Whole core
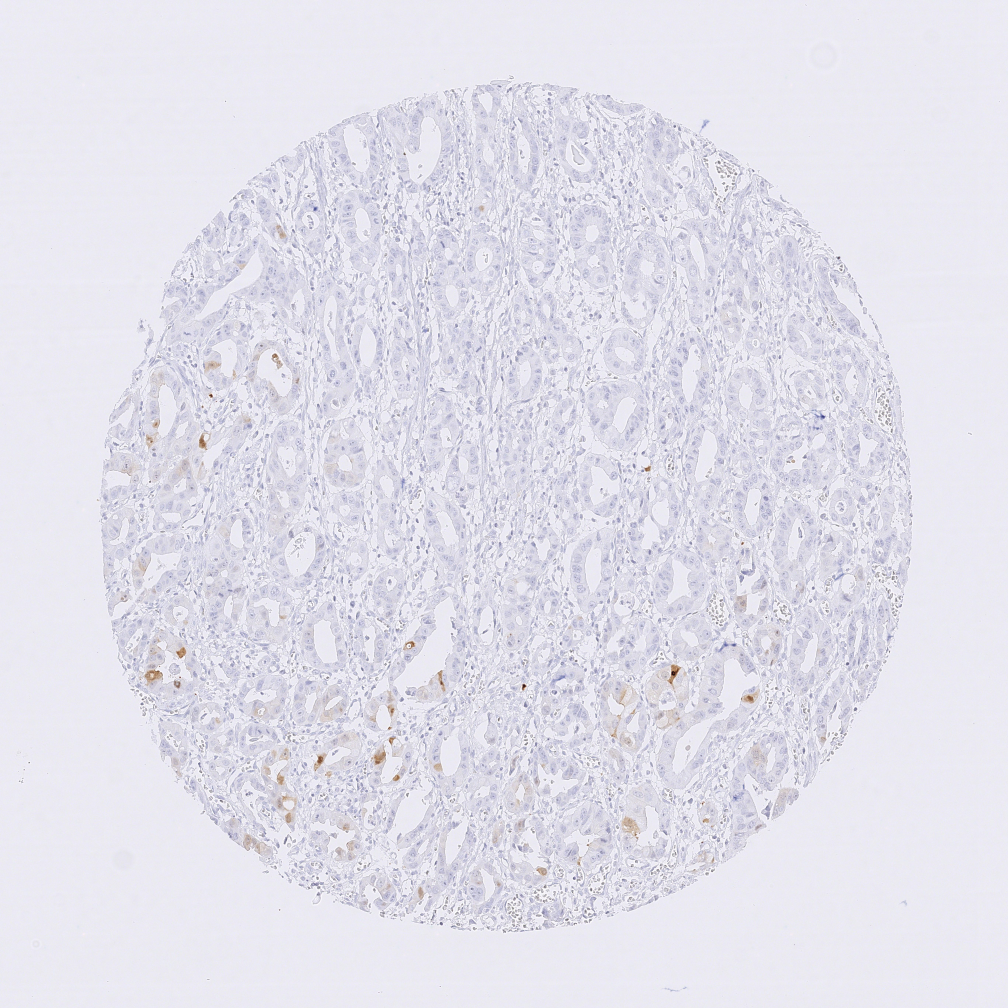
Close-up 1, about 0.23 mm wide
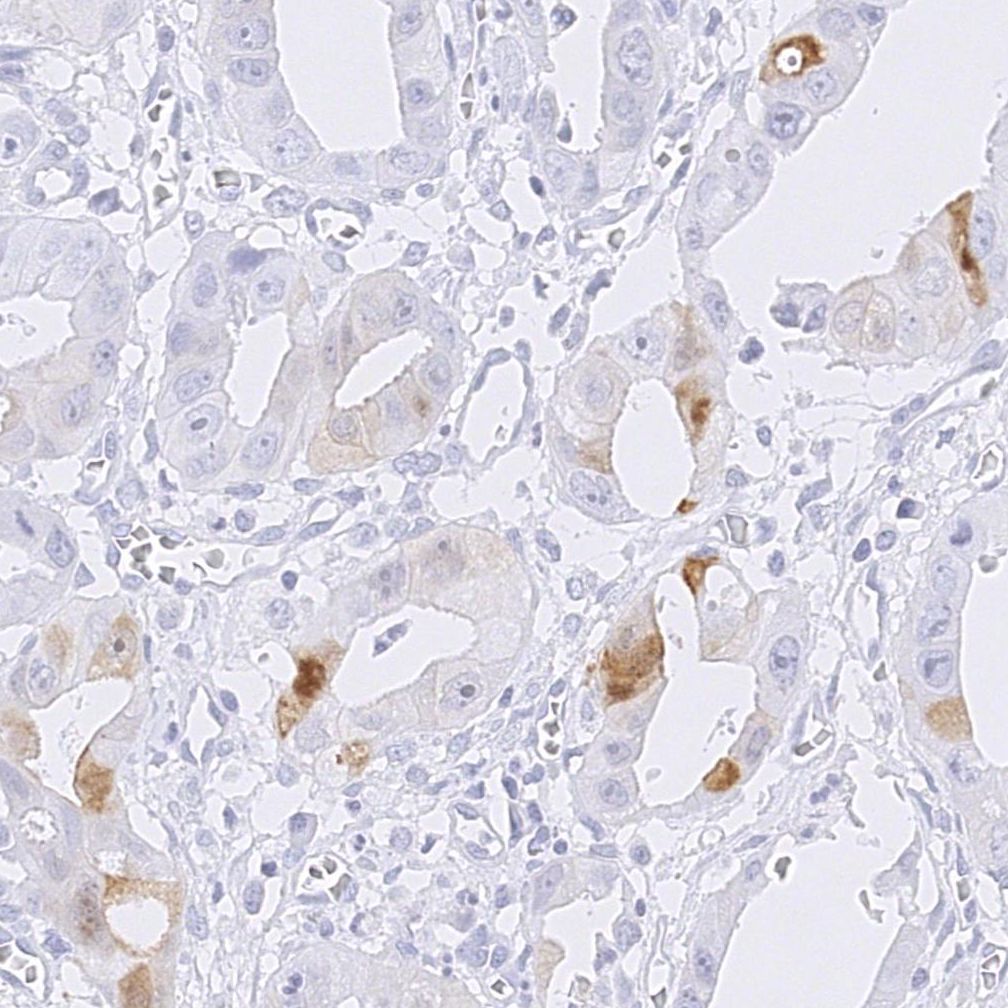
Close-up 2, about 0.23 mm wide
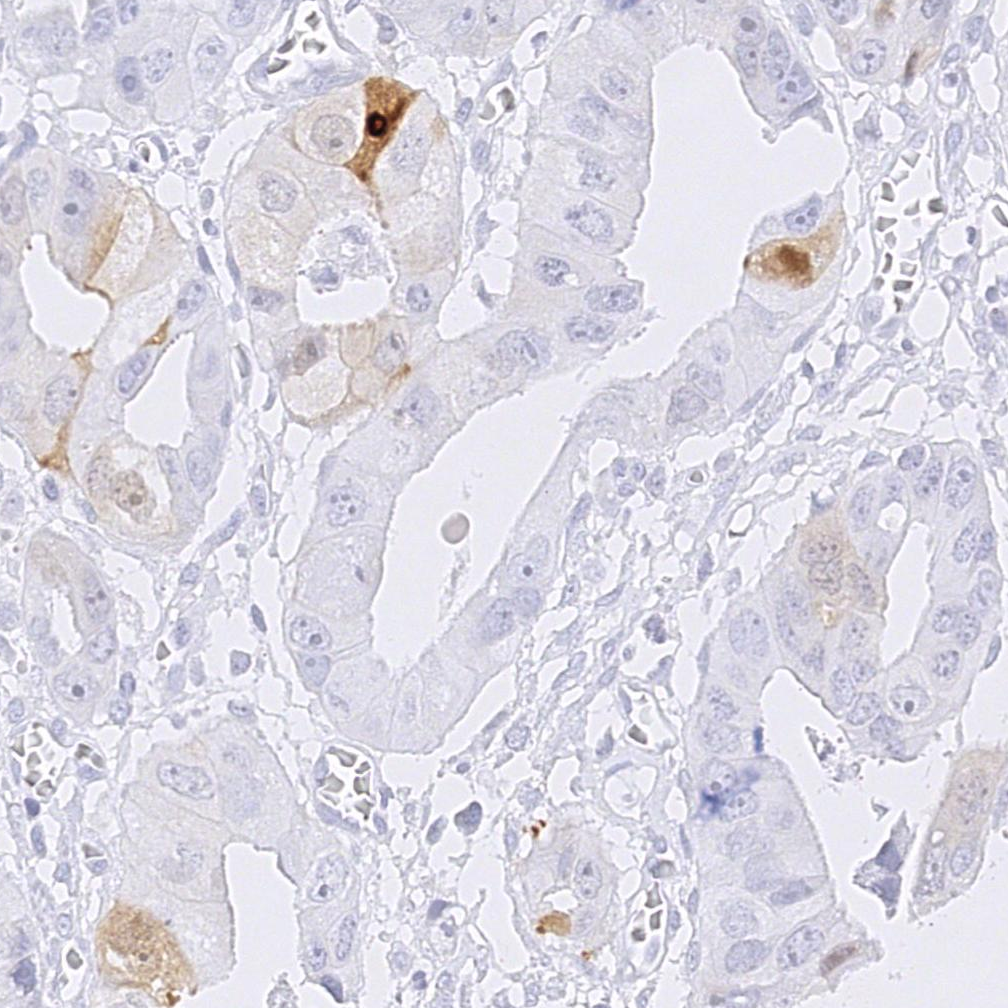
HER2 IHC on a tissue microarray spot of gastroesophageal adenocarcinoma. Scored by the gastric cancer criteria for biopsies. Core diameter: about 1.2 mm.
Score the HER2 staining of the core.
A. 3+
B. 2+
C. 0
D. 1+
D. 1+